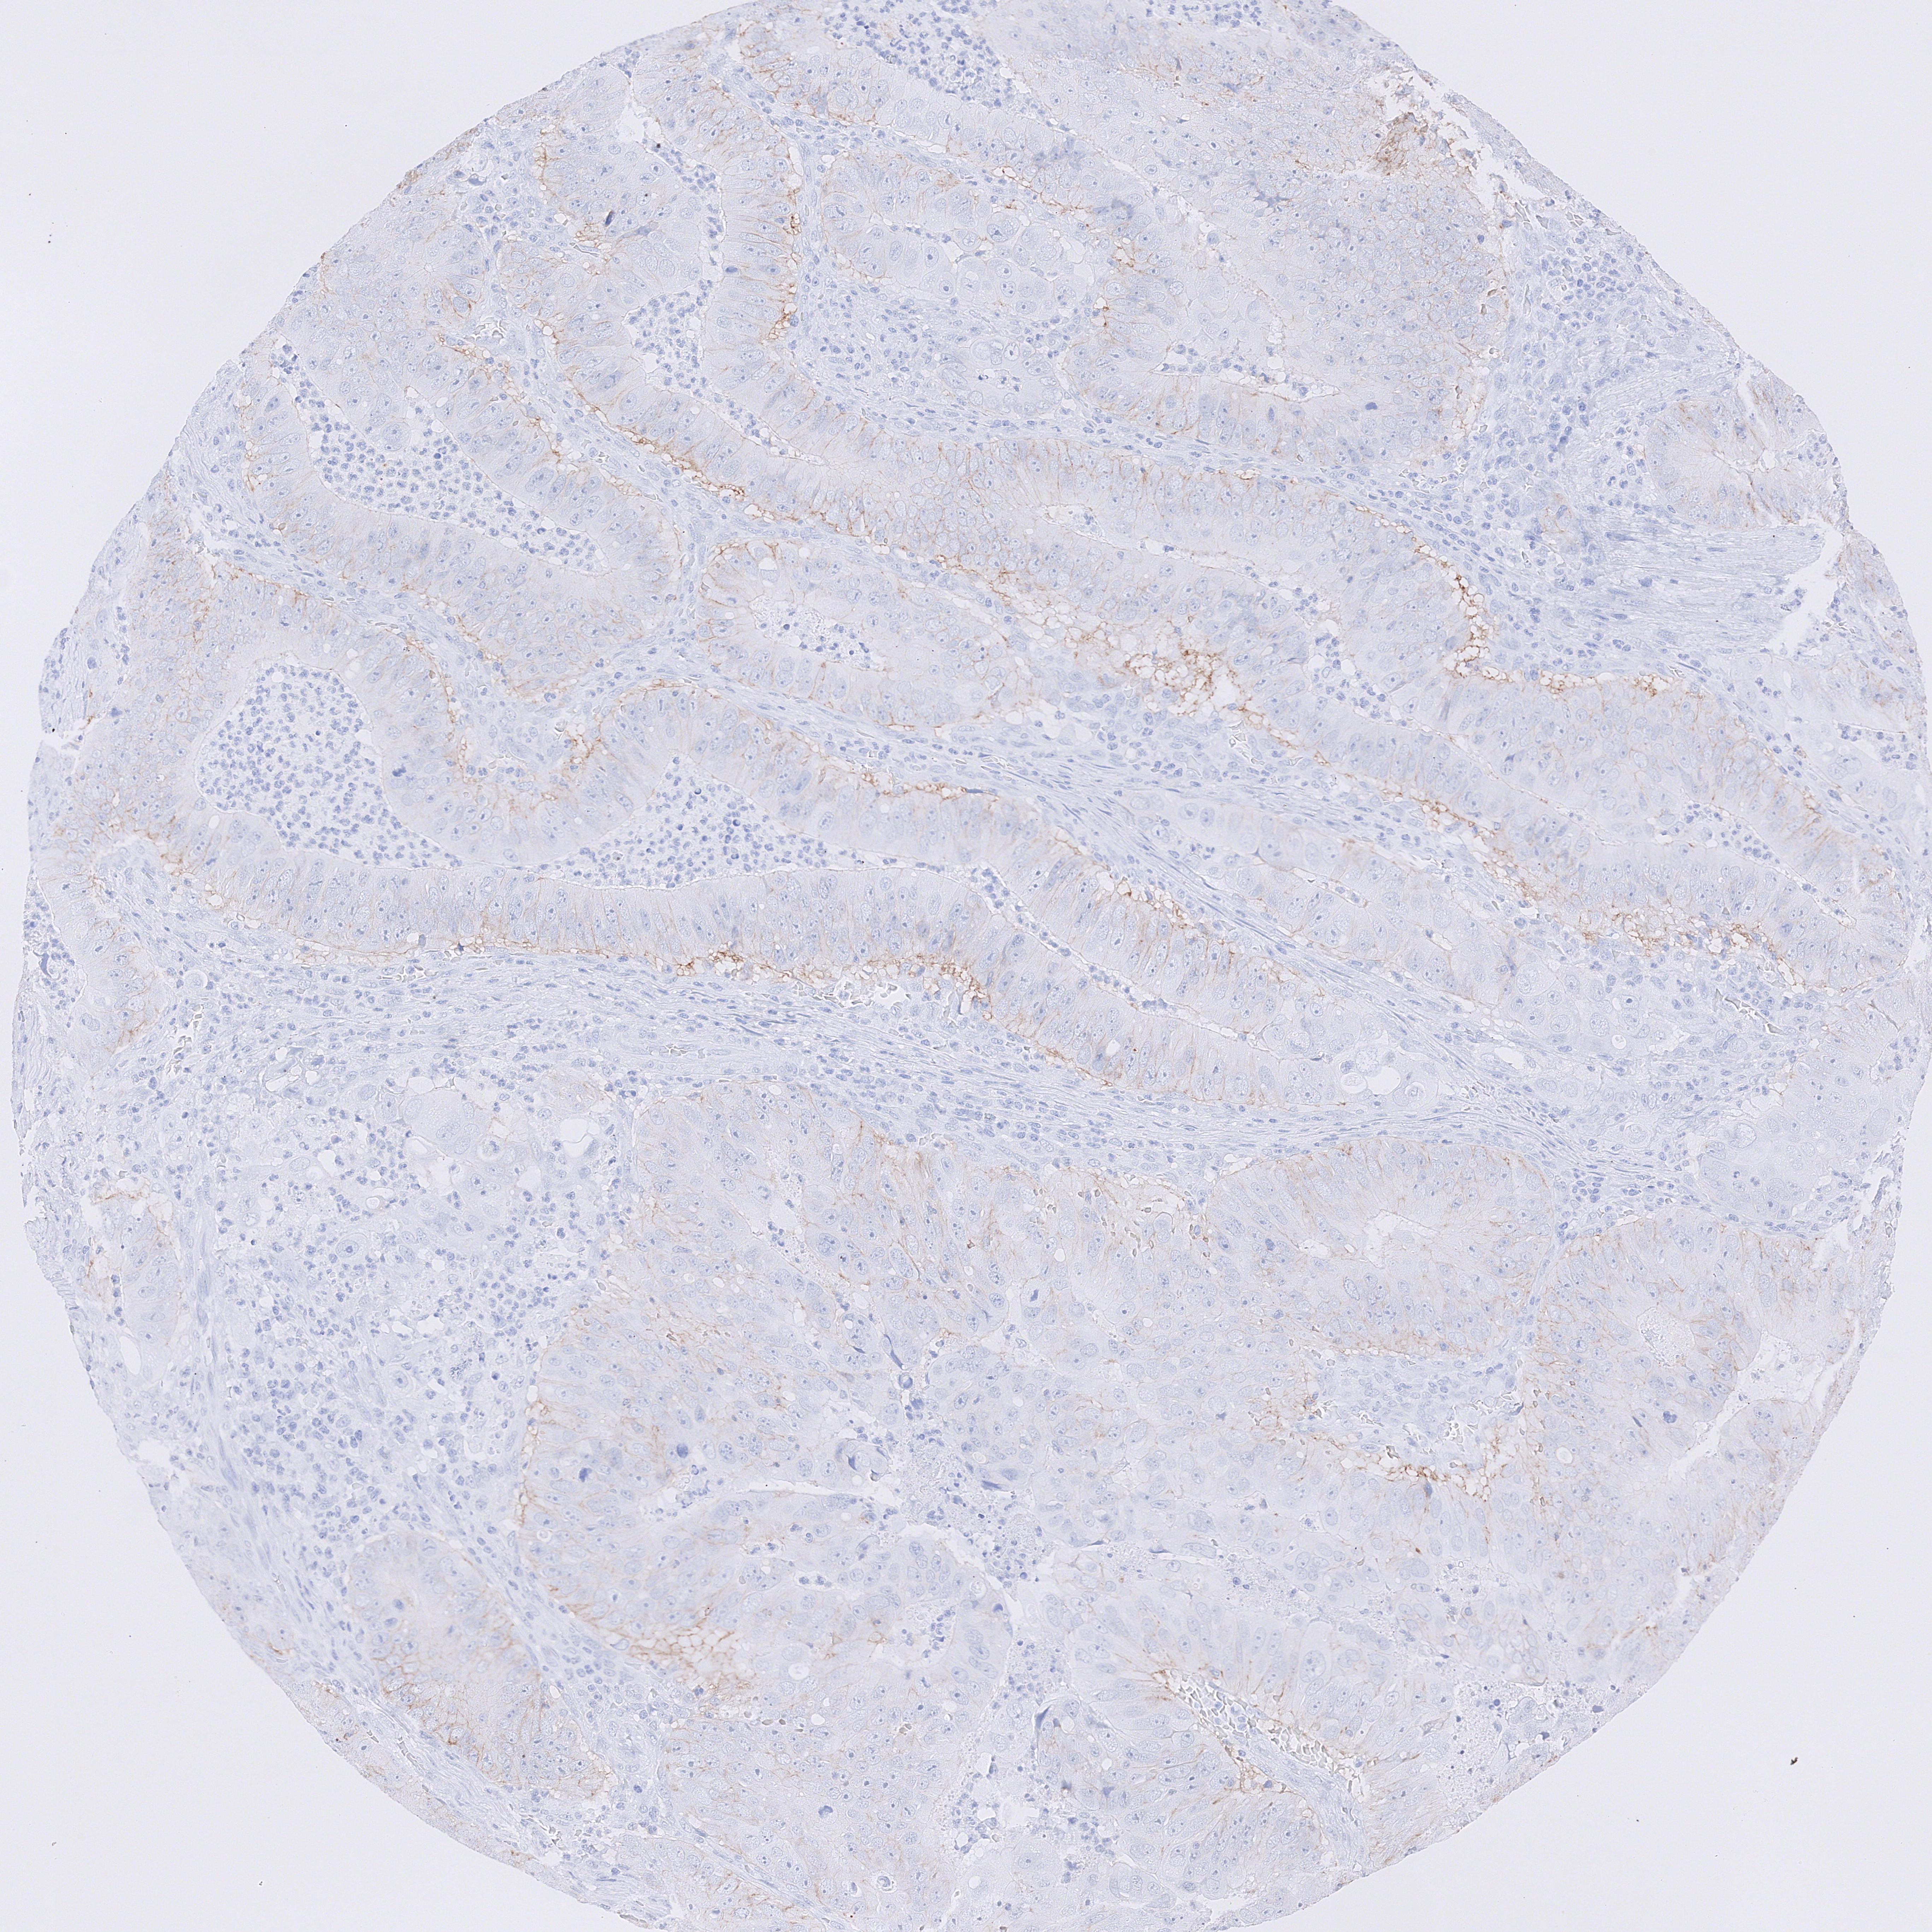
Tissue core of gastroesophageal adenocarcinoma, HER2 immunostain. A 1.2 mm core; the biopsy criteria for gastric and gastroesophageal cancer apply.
{"her2_score": "2+", "interpretation": "equivocal"}
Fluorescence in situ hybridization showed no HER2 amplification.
The final HER2 status is negative.